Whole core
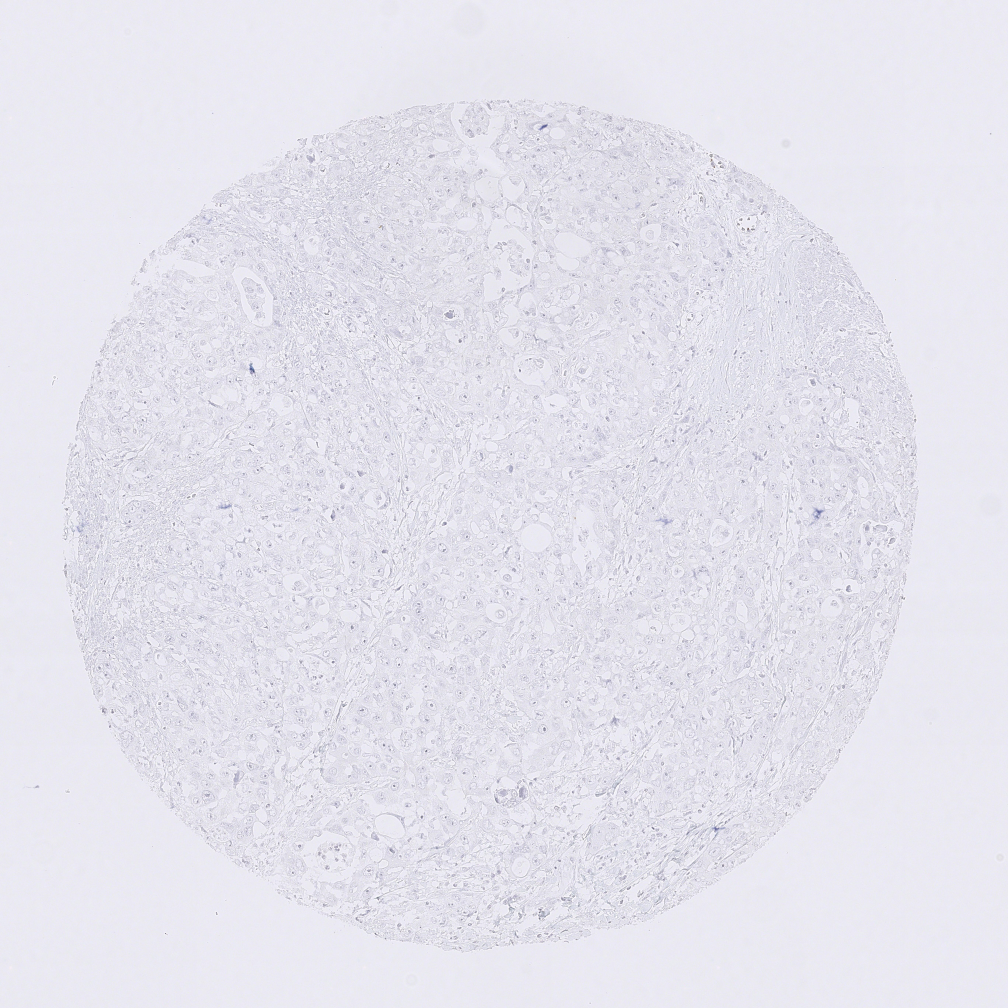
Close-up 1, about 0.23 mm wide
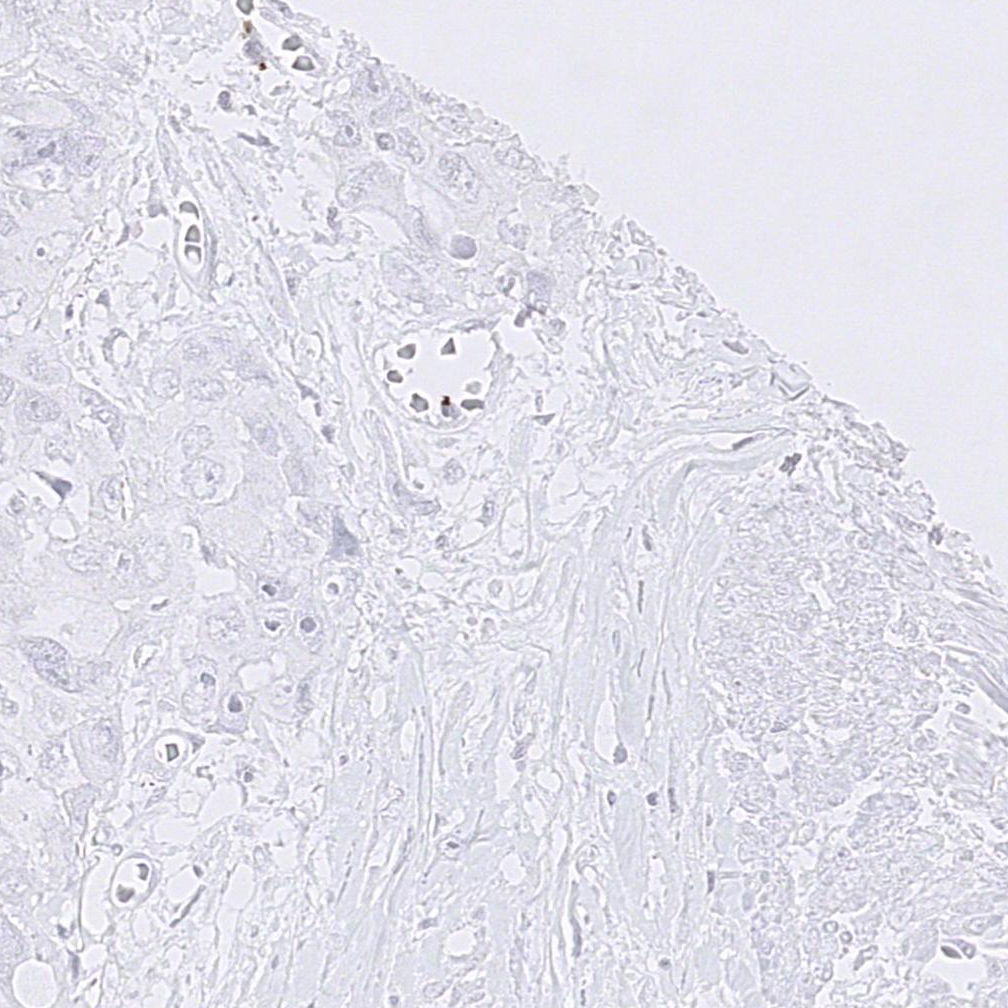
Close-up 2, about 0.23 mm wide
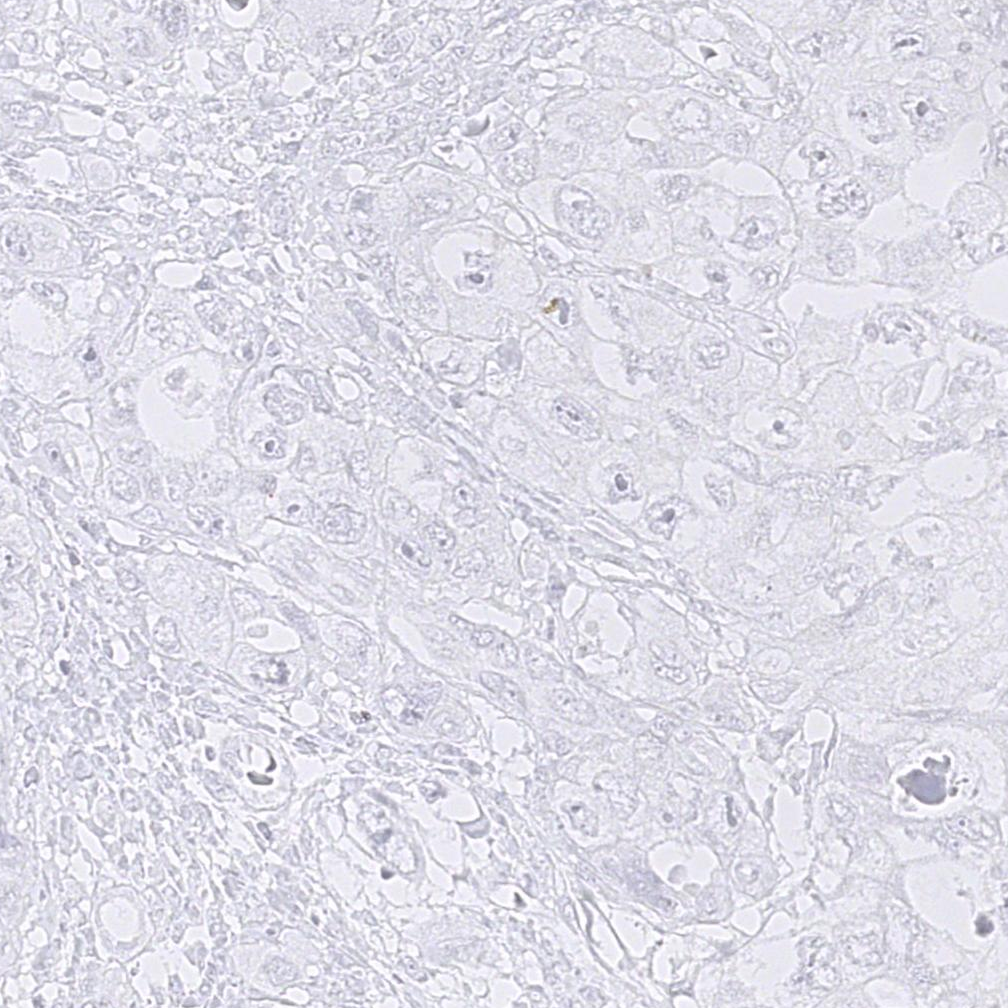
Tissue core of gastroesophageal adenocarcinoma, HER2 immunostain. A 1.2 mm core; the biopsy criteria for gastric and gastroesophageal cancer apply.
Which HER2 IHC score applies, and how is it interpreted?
HER2 IHC score 0, defined as no membrane staining, or staining in fewer than 5 tumor cells. The result is negative.